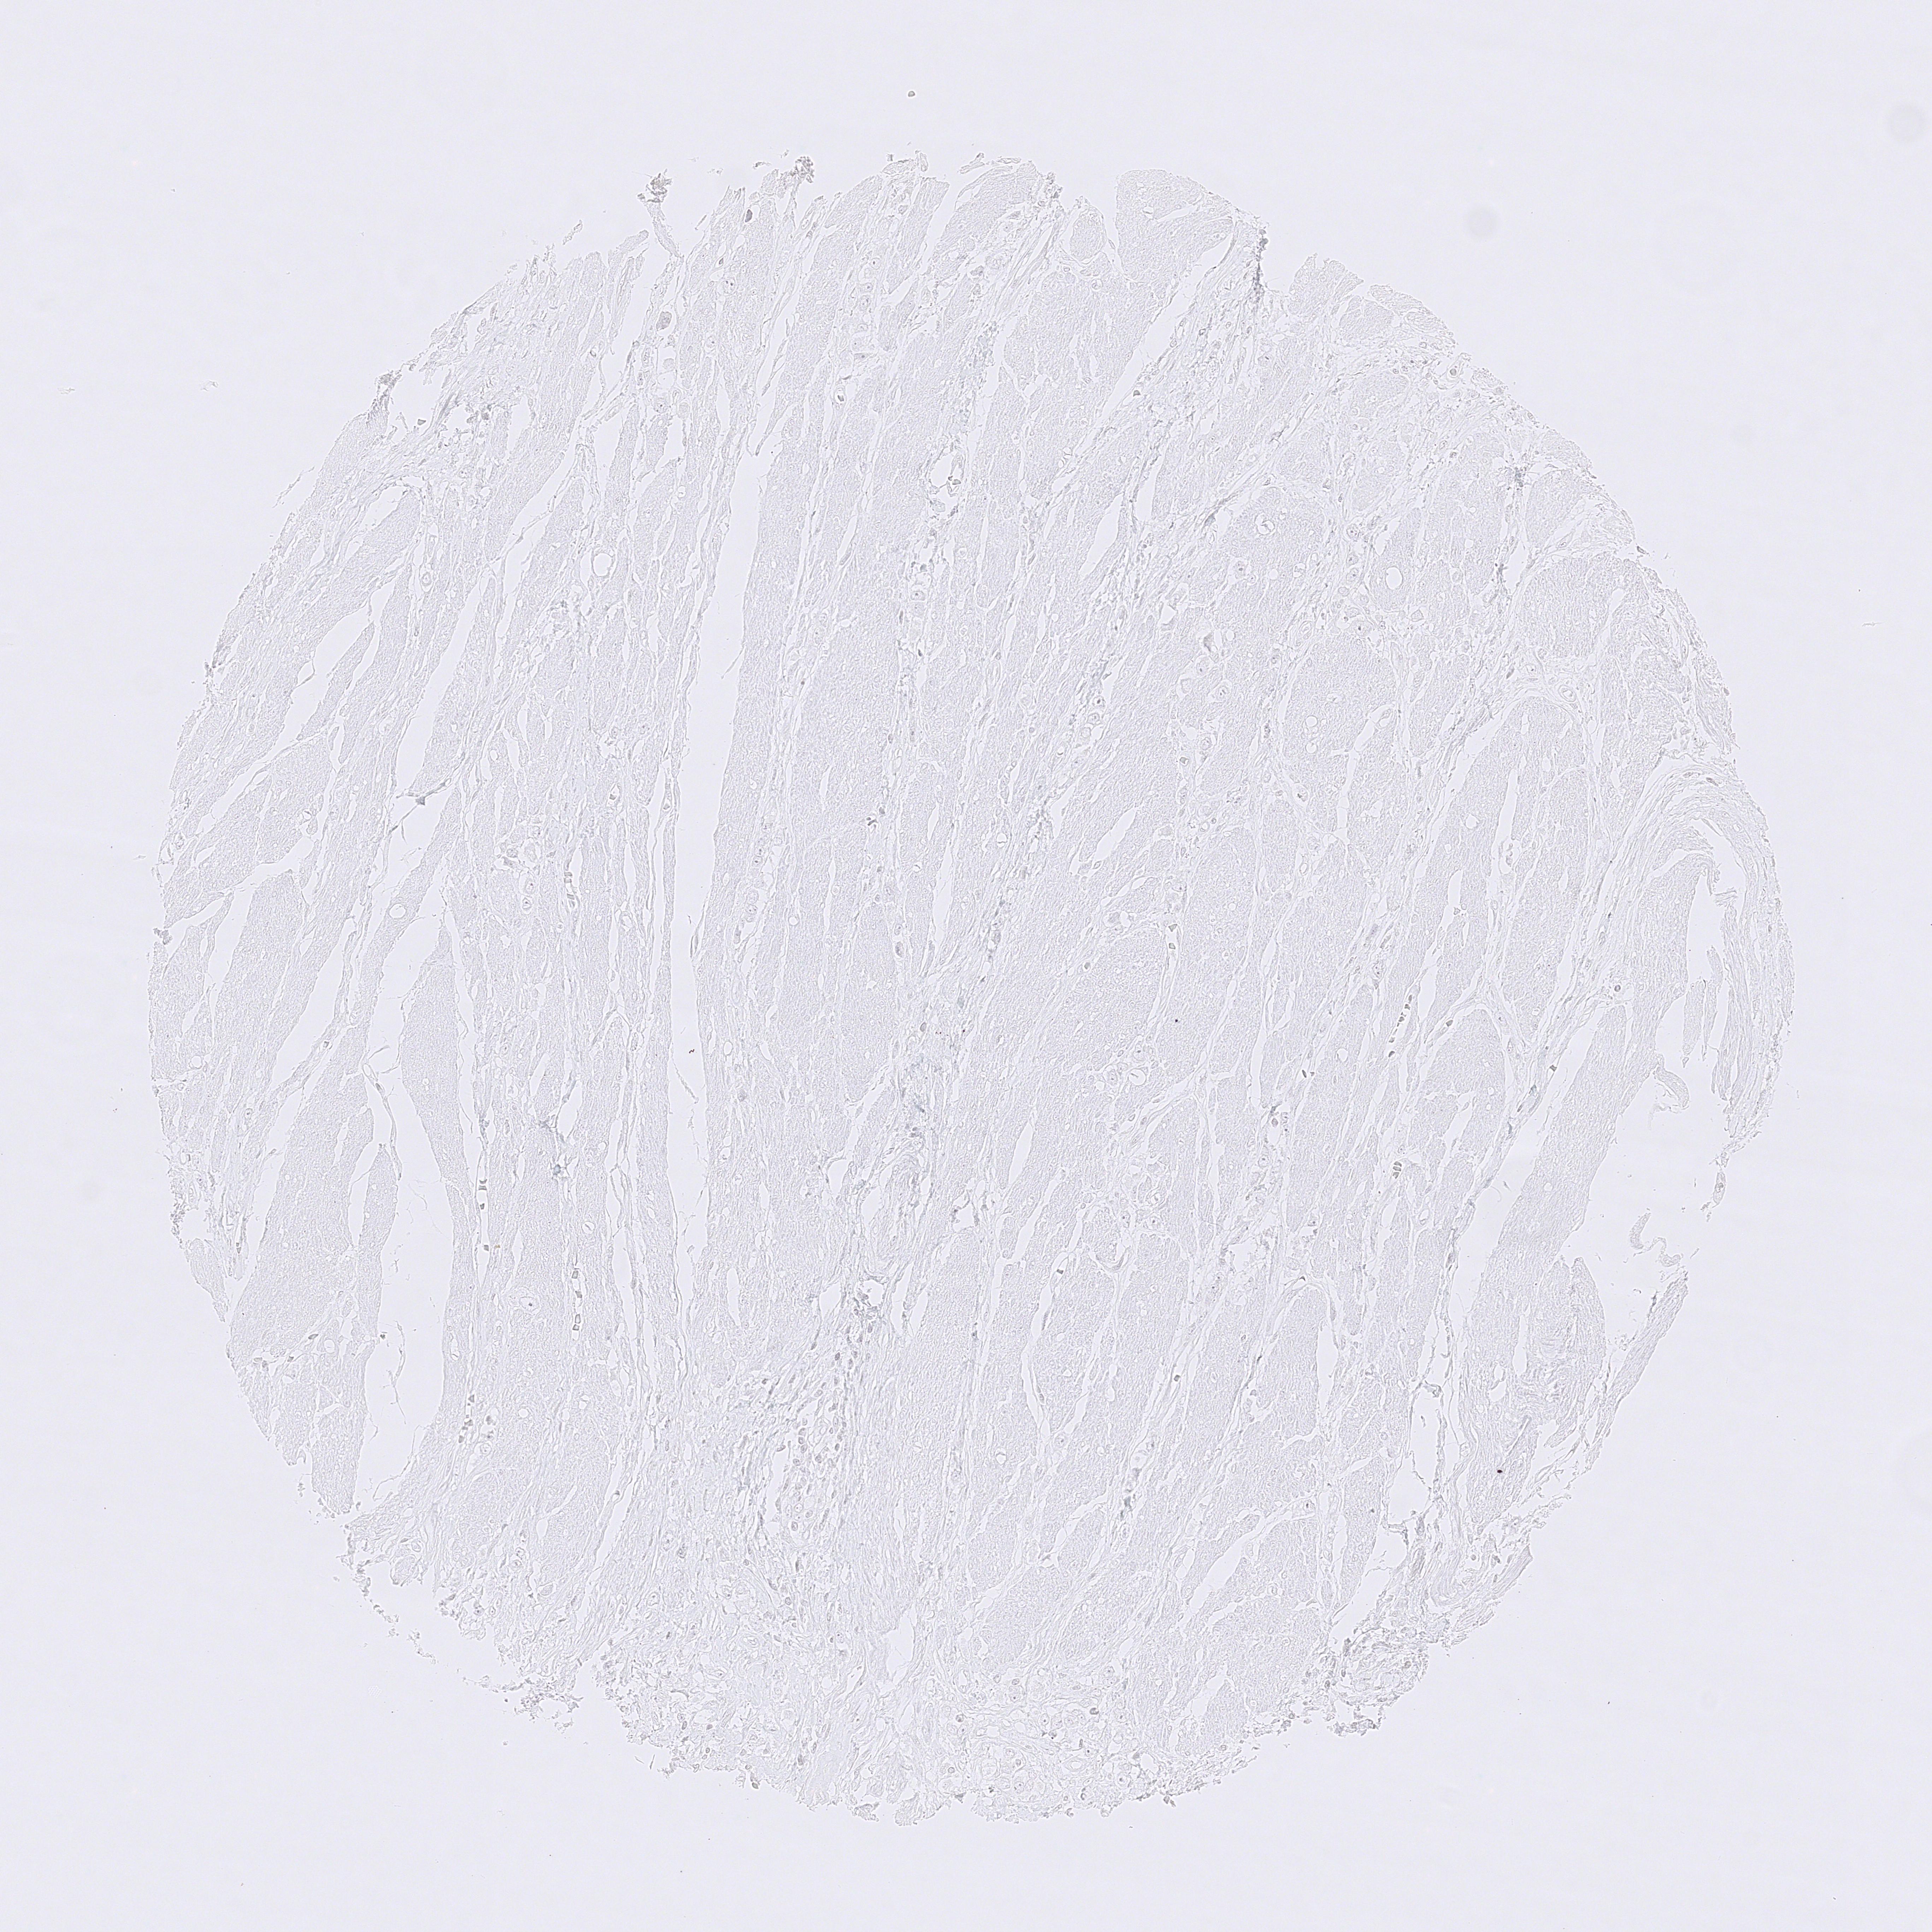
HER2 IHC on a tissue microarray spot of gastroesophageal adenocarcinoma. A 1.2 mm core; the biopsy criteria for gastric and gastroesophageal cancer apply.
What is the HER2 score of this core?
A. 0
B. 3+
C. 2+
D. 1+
A. 0